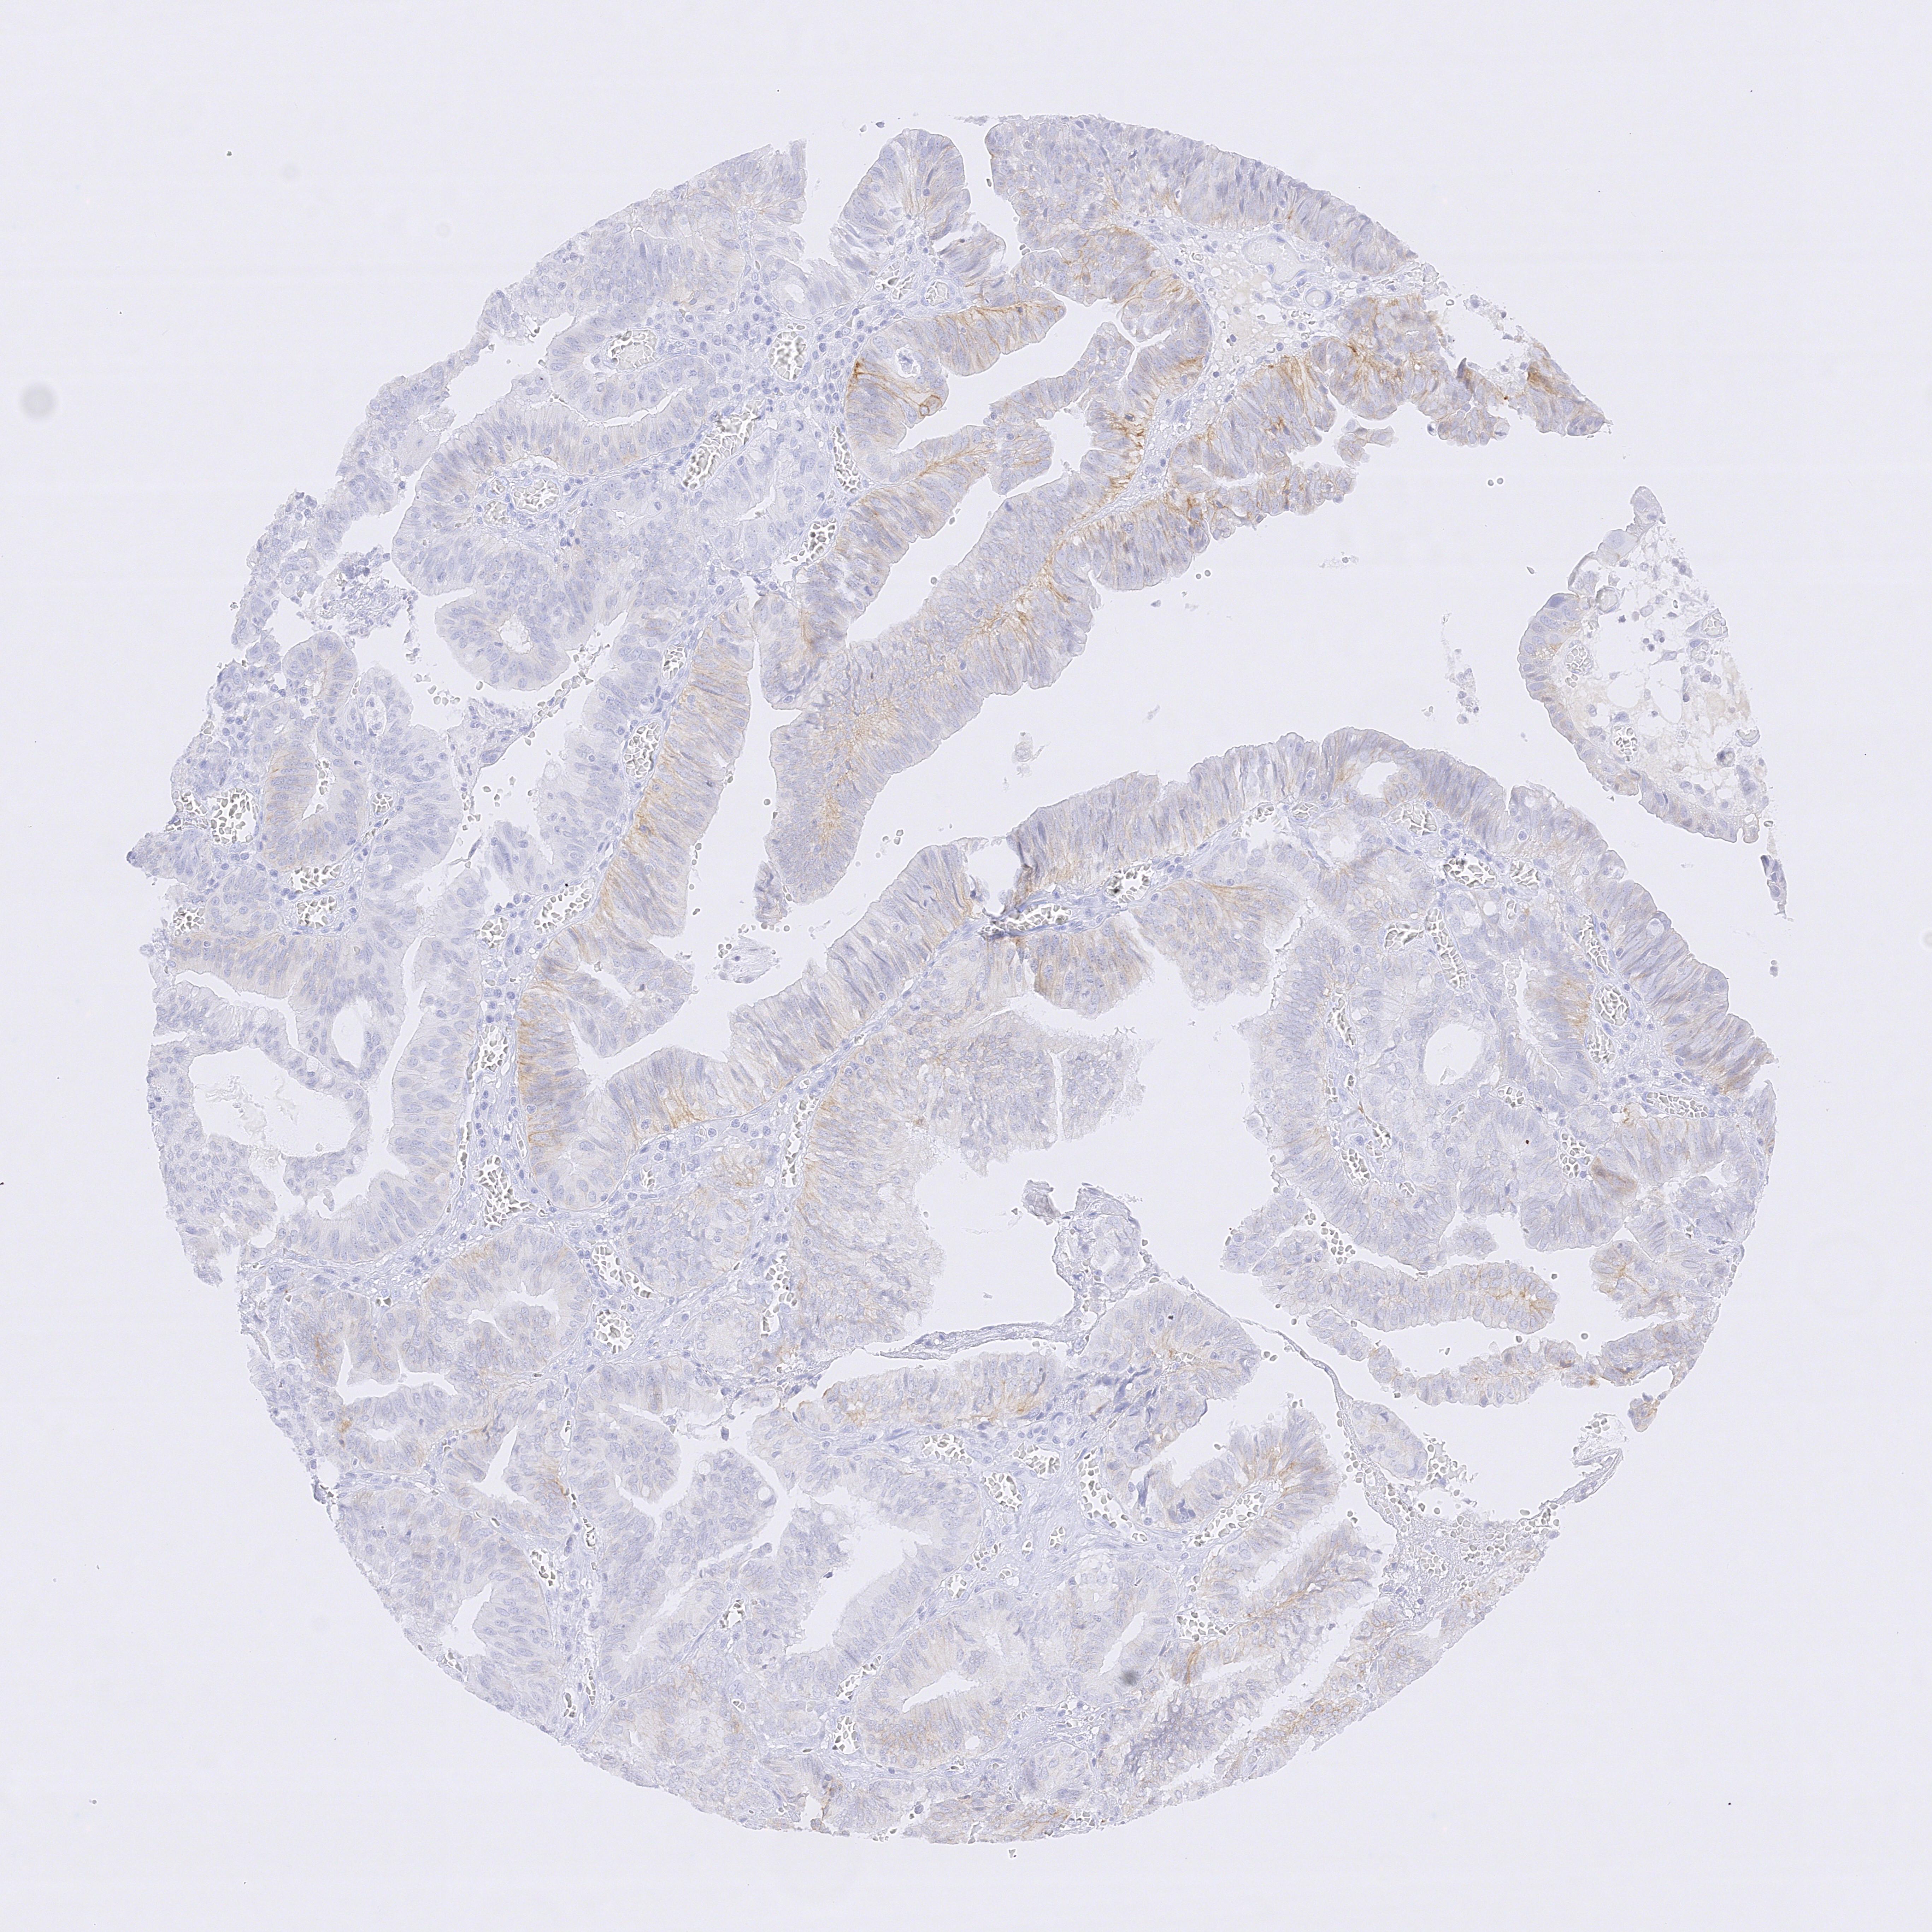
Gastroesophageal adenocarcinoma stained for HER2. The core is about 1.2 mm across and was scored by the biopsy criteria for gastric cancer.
{"her2_score": "0", "interpretation": "negative"}